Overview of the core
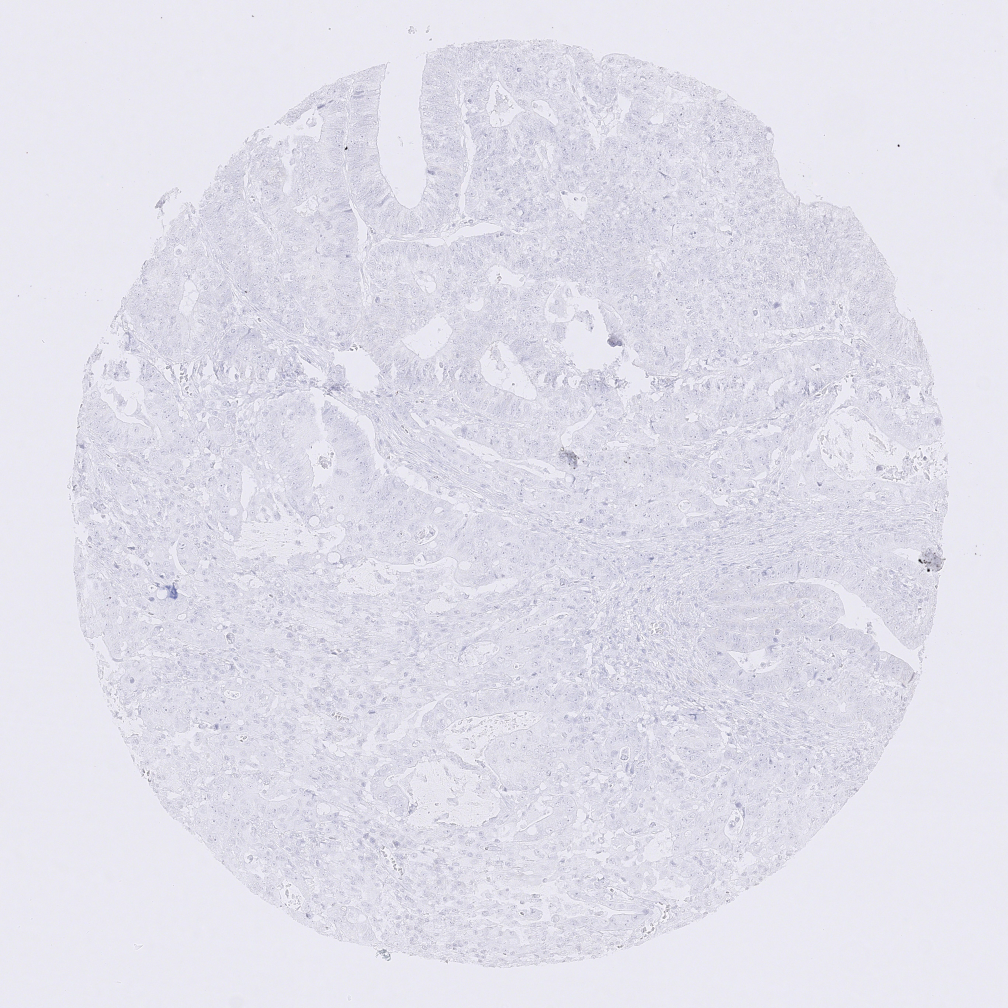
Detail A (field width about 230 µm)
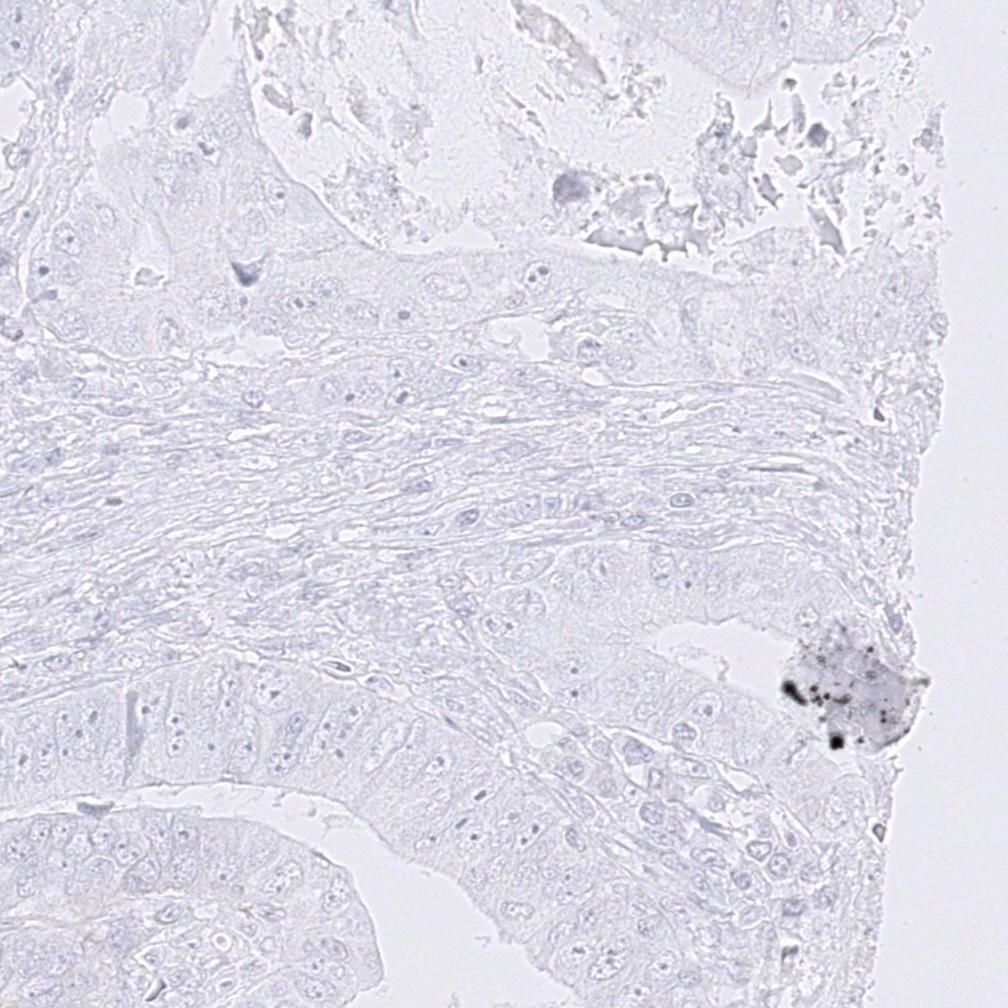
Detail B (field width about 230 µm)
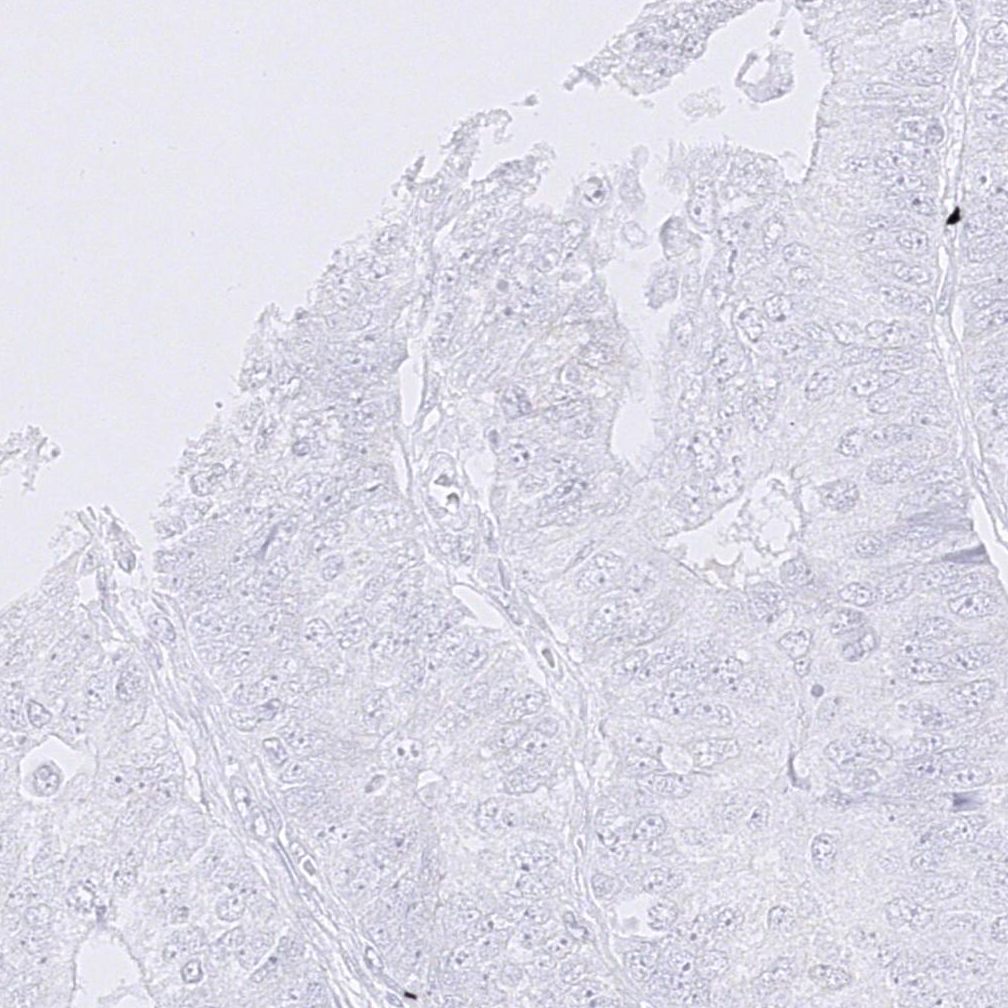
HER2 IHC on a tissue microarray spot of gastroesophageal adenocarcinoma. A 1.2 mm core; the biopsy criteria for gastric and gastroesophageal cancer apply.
{"her2_score": "0", "interpretation": "negative"}